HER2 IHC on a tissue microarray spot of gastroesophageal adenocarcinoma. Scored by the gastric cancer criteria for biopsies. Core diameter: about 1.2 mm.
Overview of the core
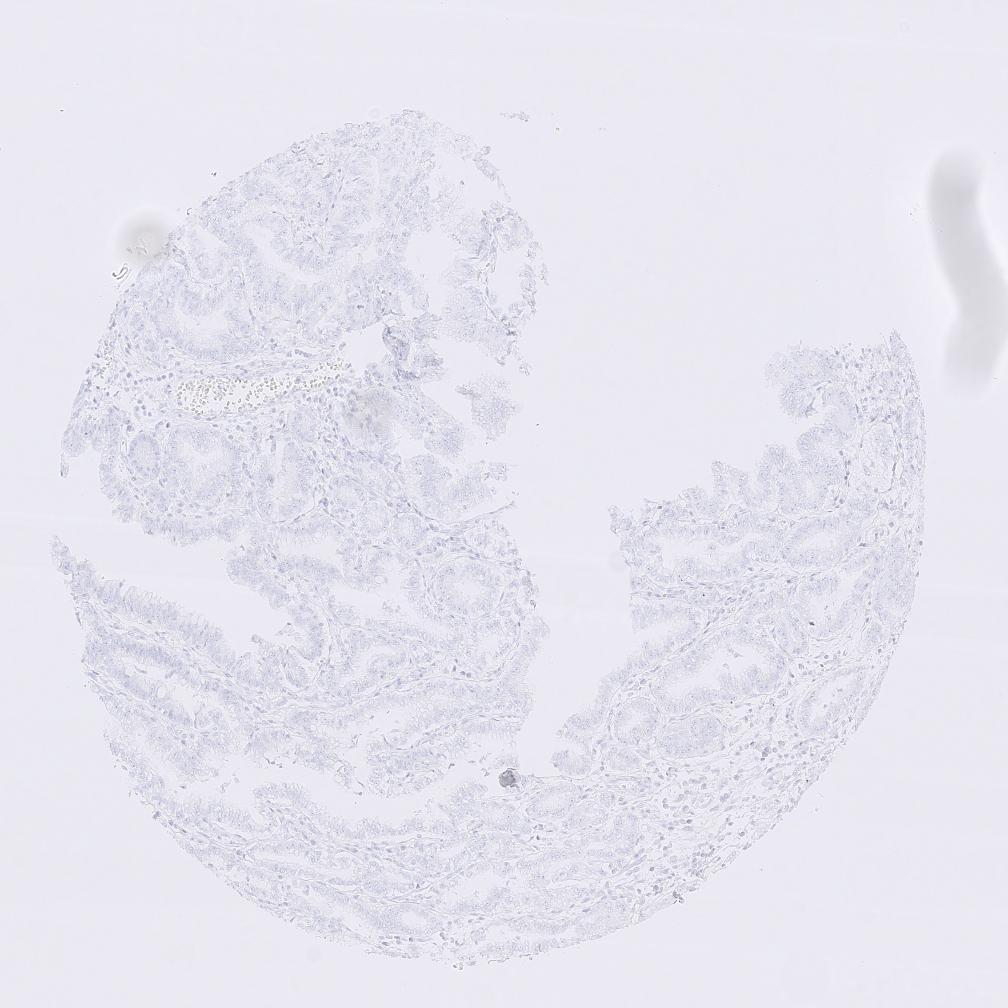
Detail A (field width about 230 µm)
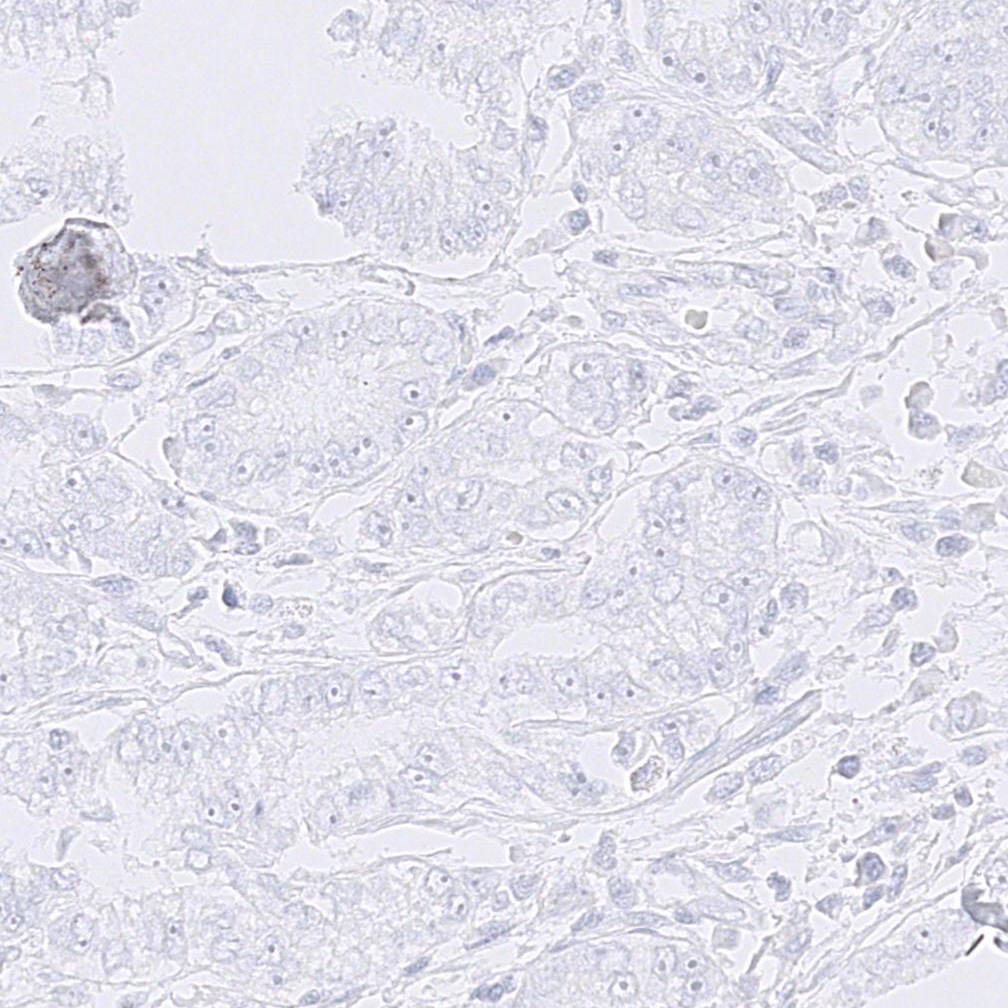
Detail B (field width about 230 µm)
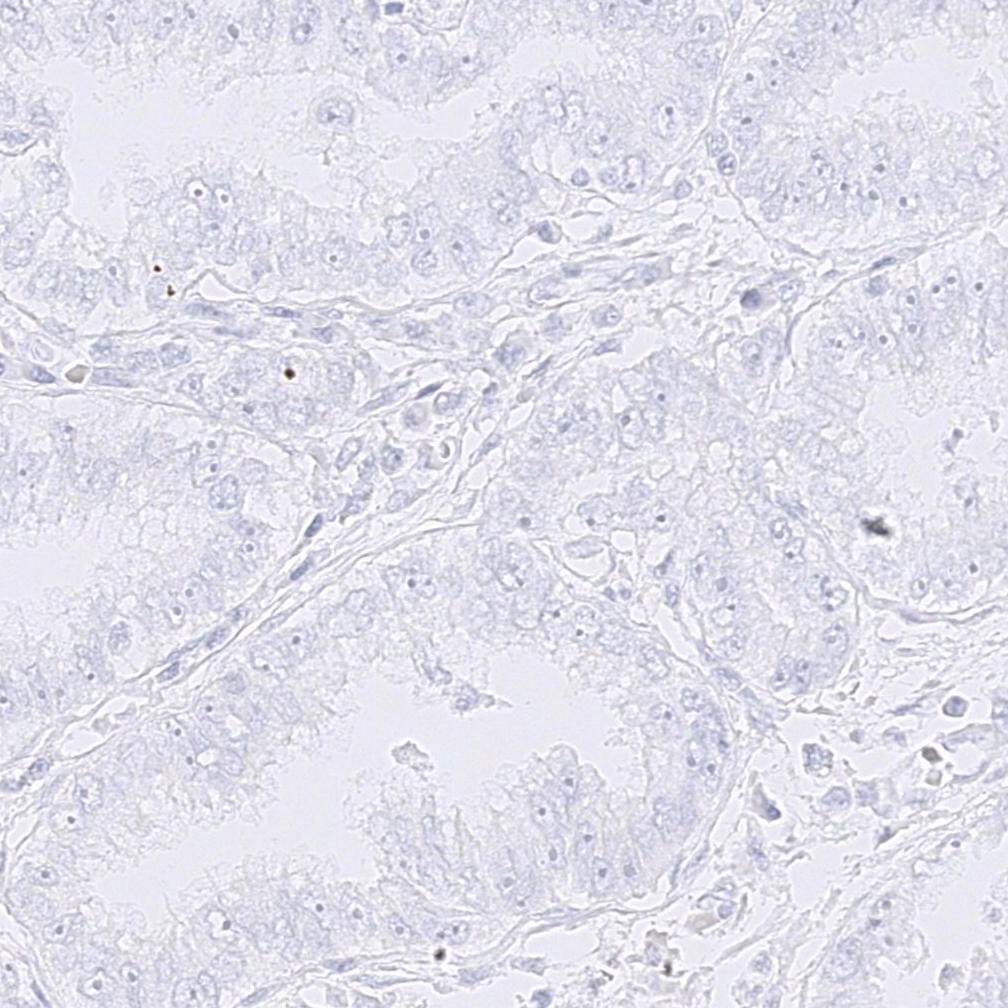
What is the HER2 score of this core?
HER2 score: 0, negative. This score means no membrane staining, or staining in fewer than 5 tumor cells.